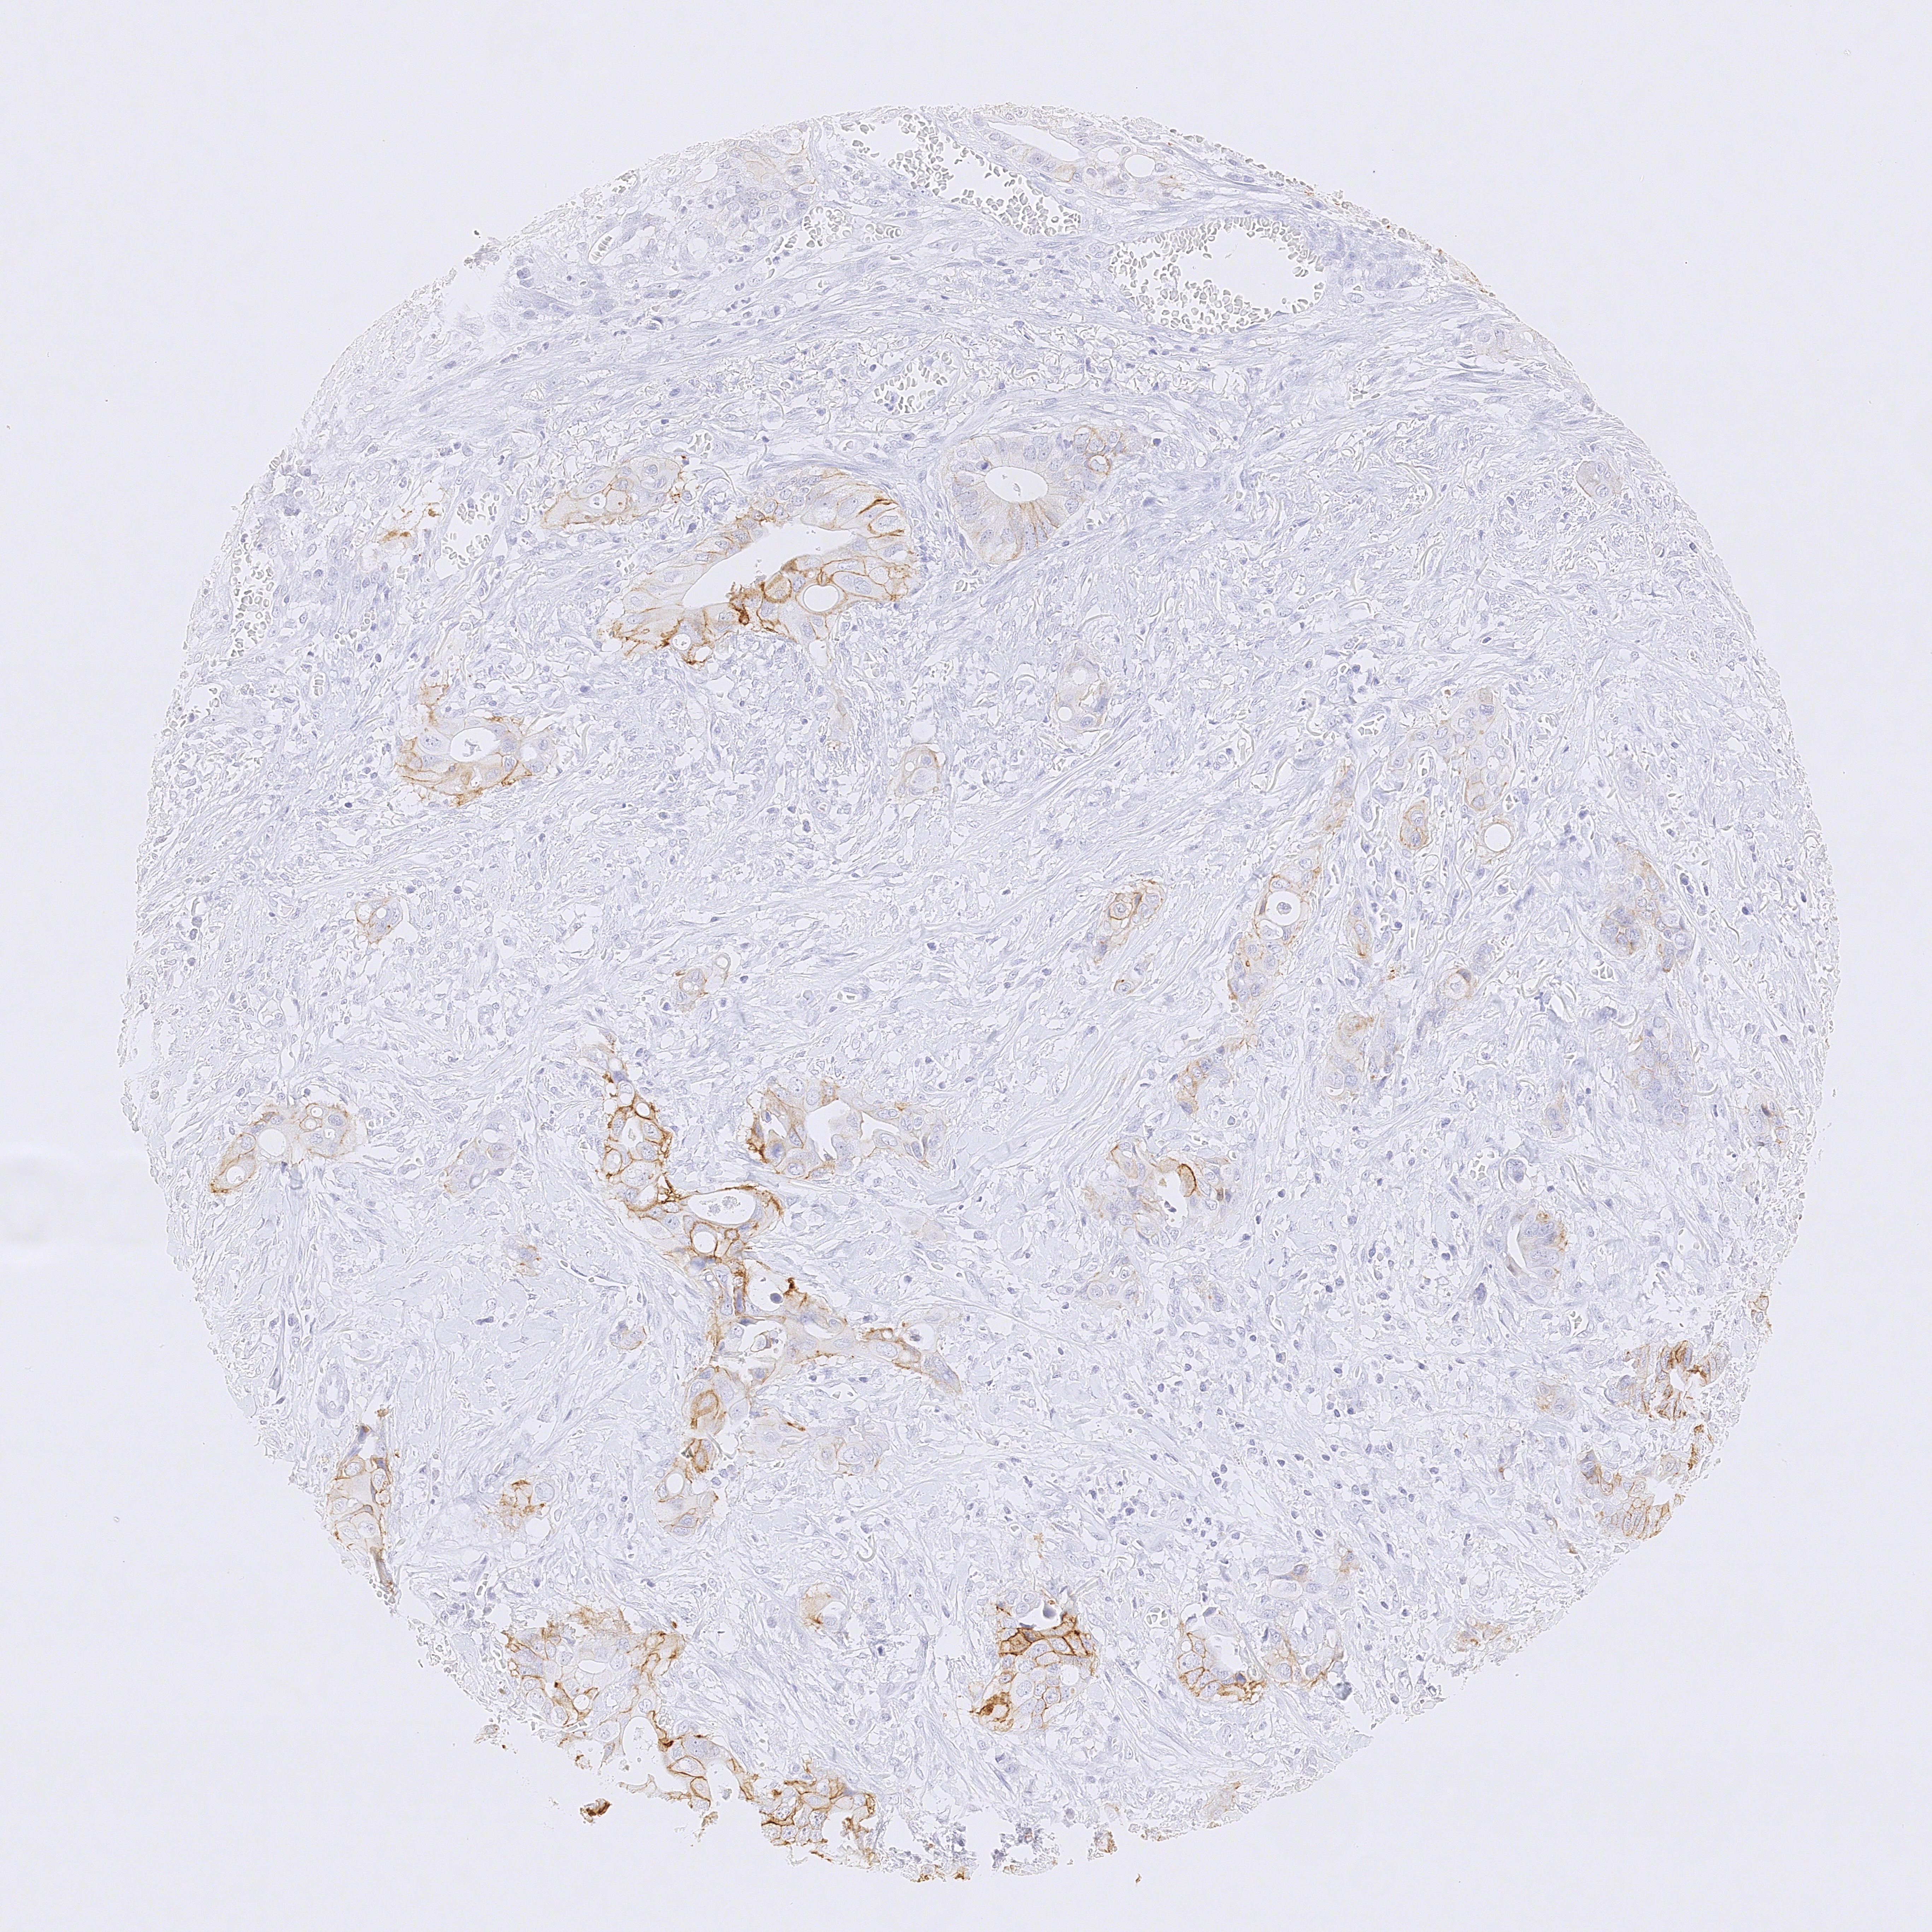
Gastroesophageal adenocarcinoma stained for HER2.
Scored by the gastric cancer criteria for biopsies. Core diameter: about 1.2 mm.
HER2 IHC score: 2+
Interpretation: equivocal. In situ hybridization is needed.
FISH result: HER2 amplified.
Final HER2 status: positive.